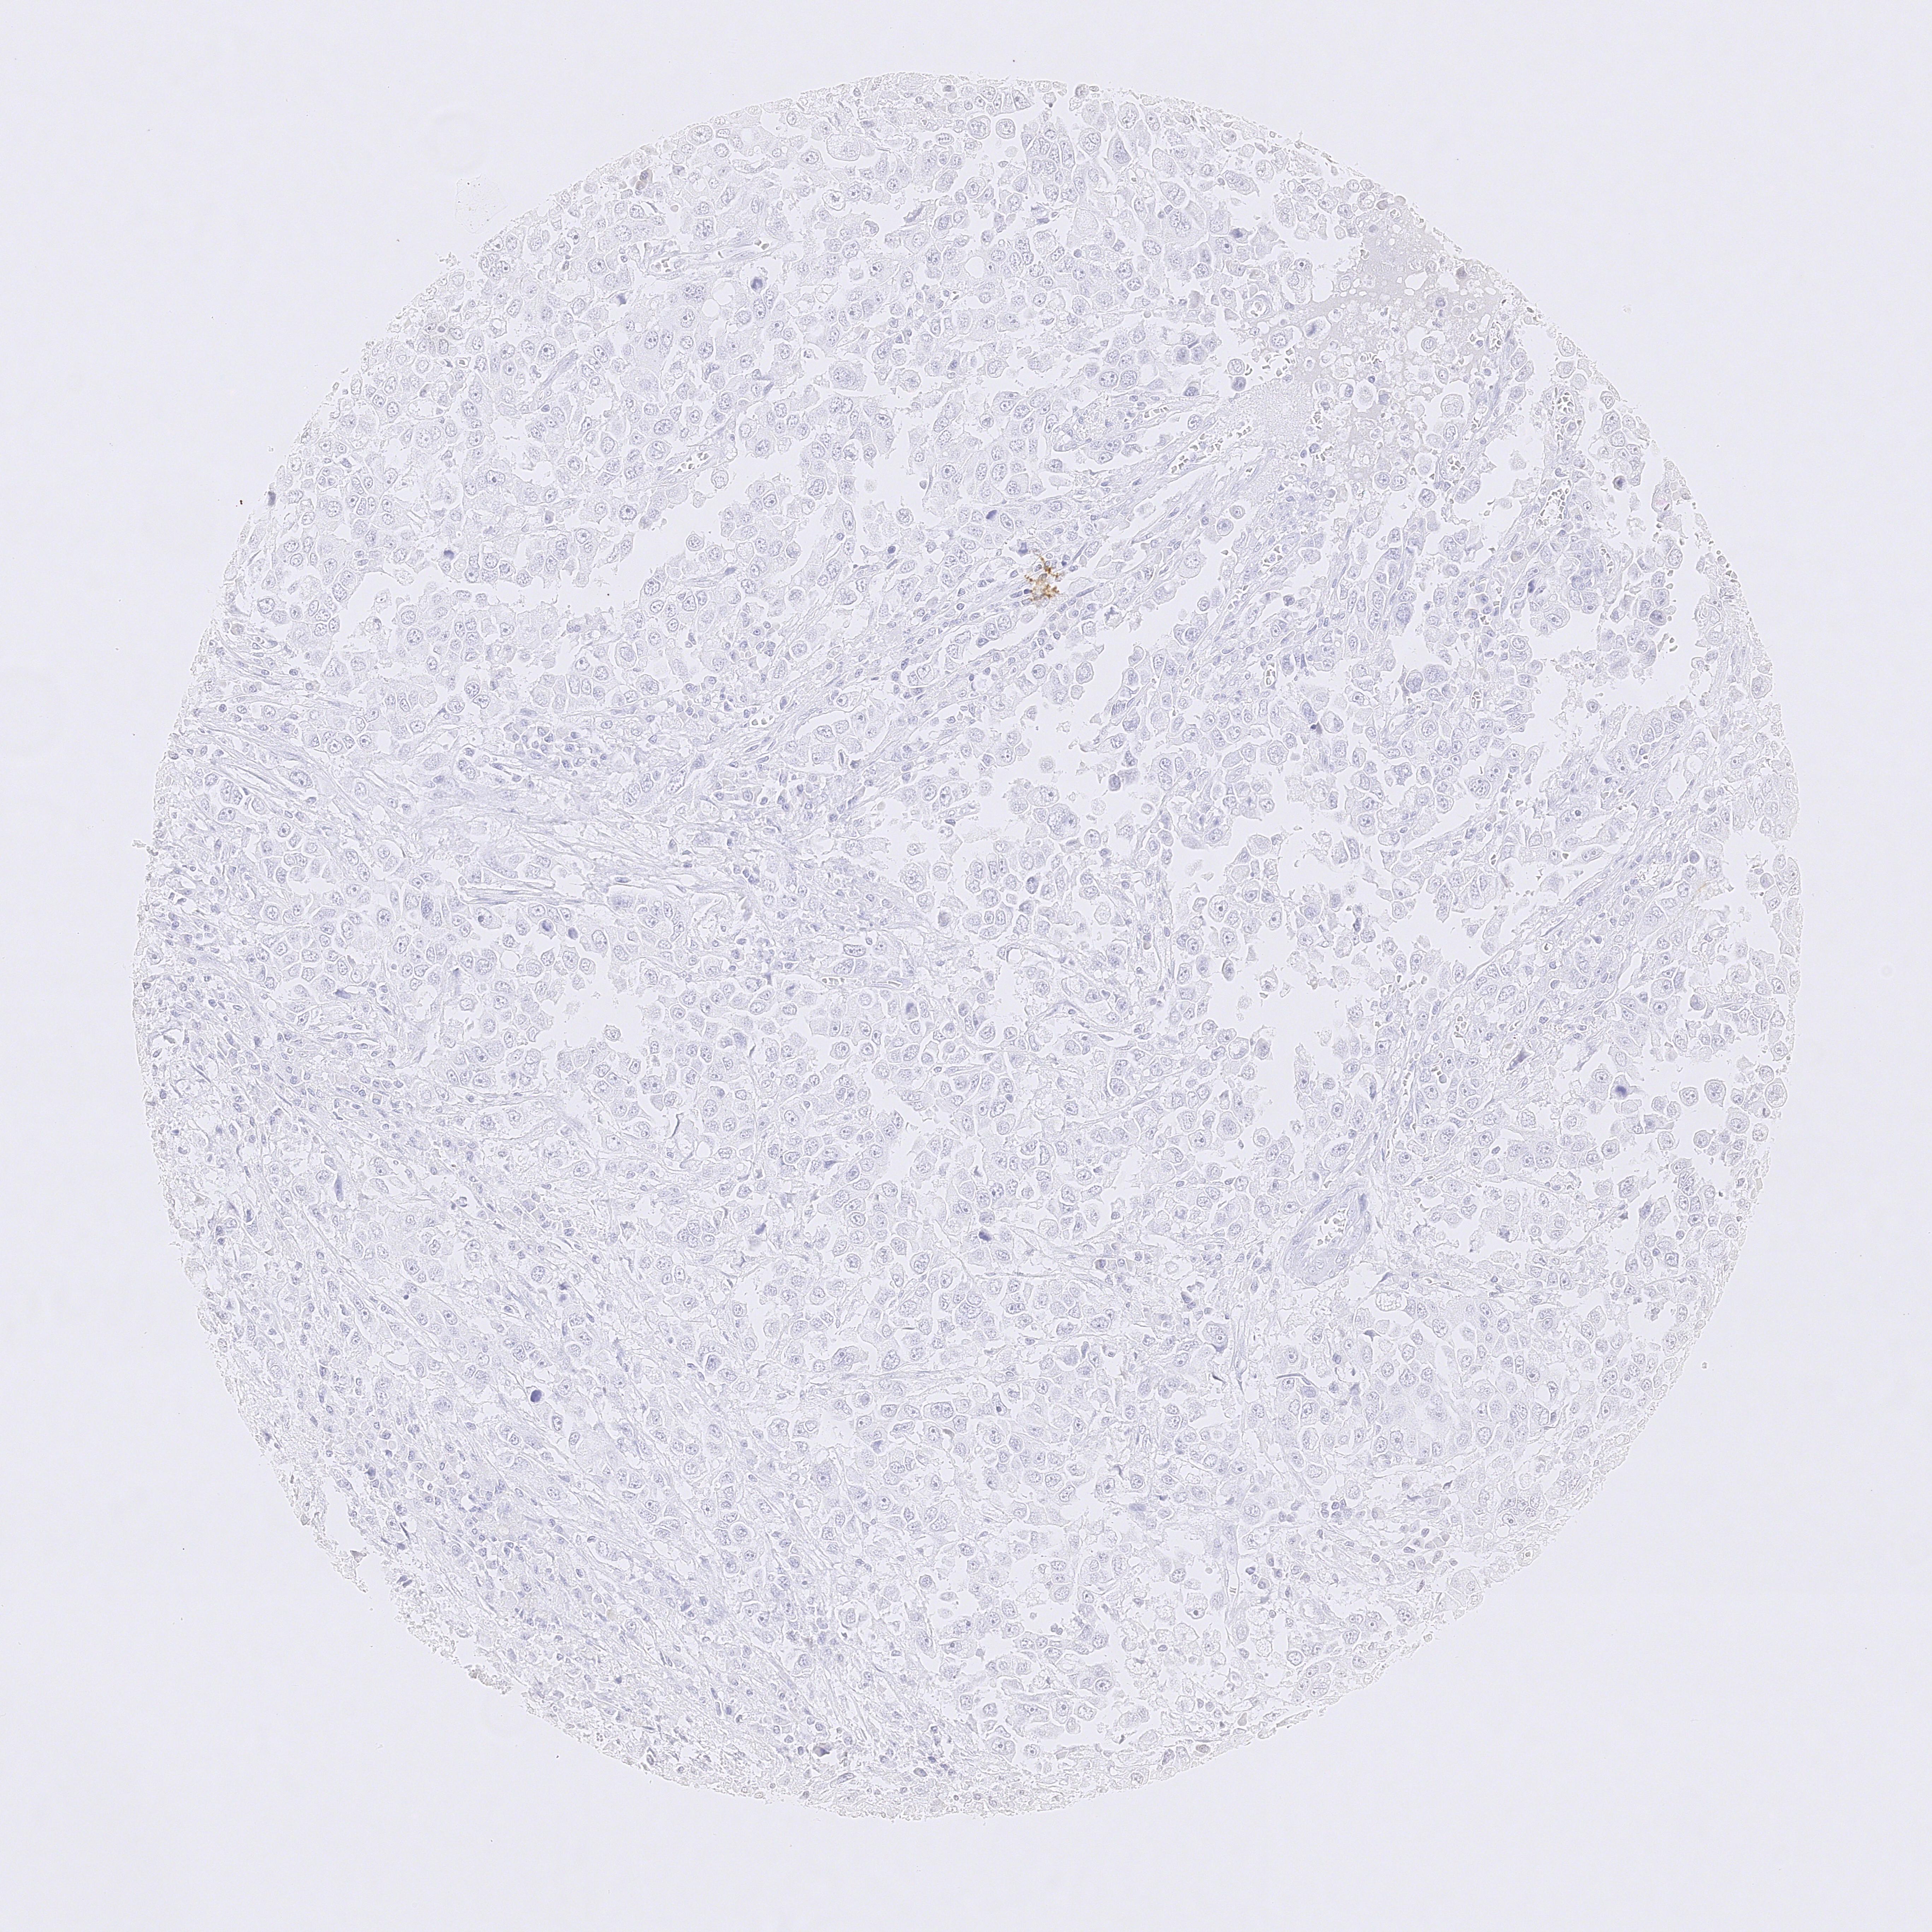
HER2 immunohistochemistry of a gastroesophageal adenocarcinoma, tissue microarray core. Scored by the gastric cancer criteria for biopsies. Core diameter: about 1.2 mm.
IHC score: 0
Interpretation: negative